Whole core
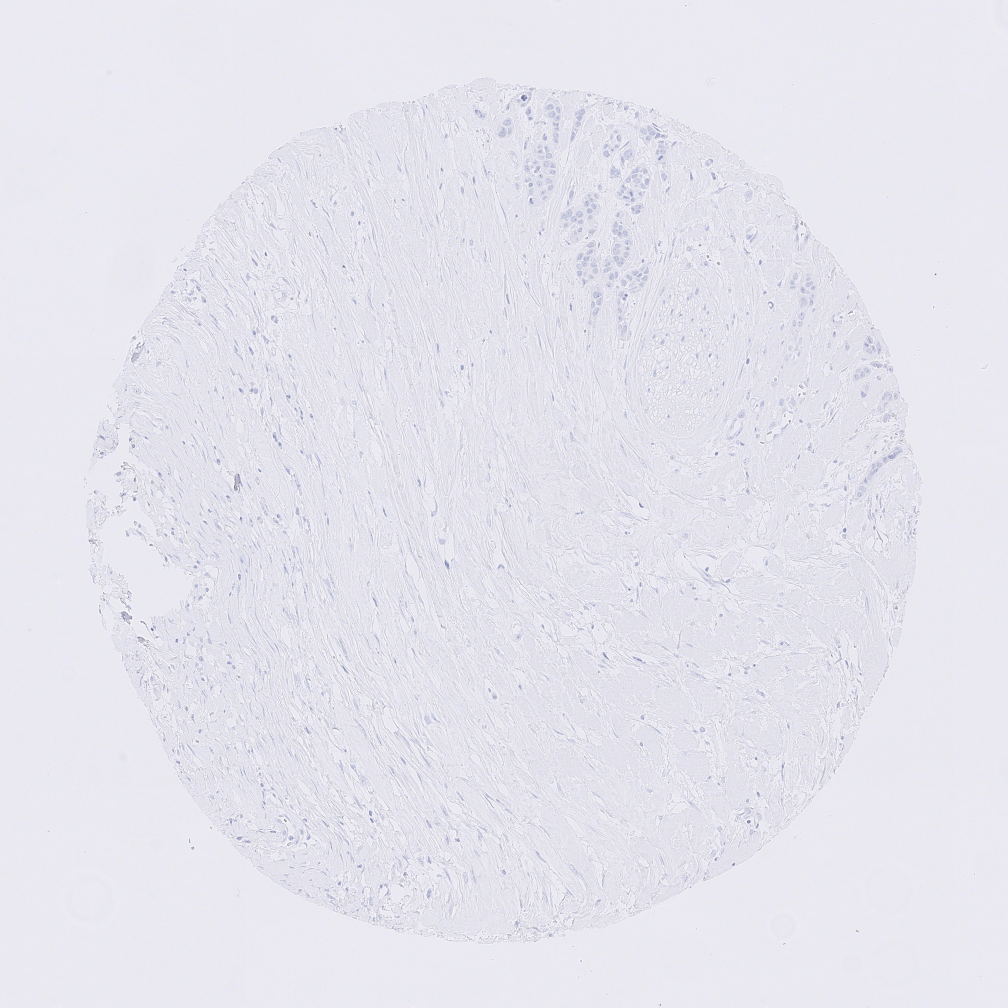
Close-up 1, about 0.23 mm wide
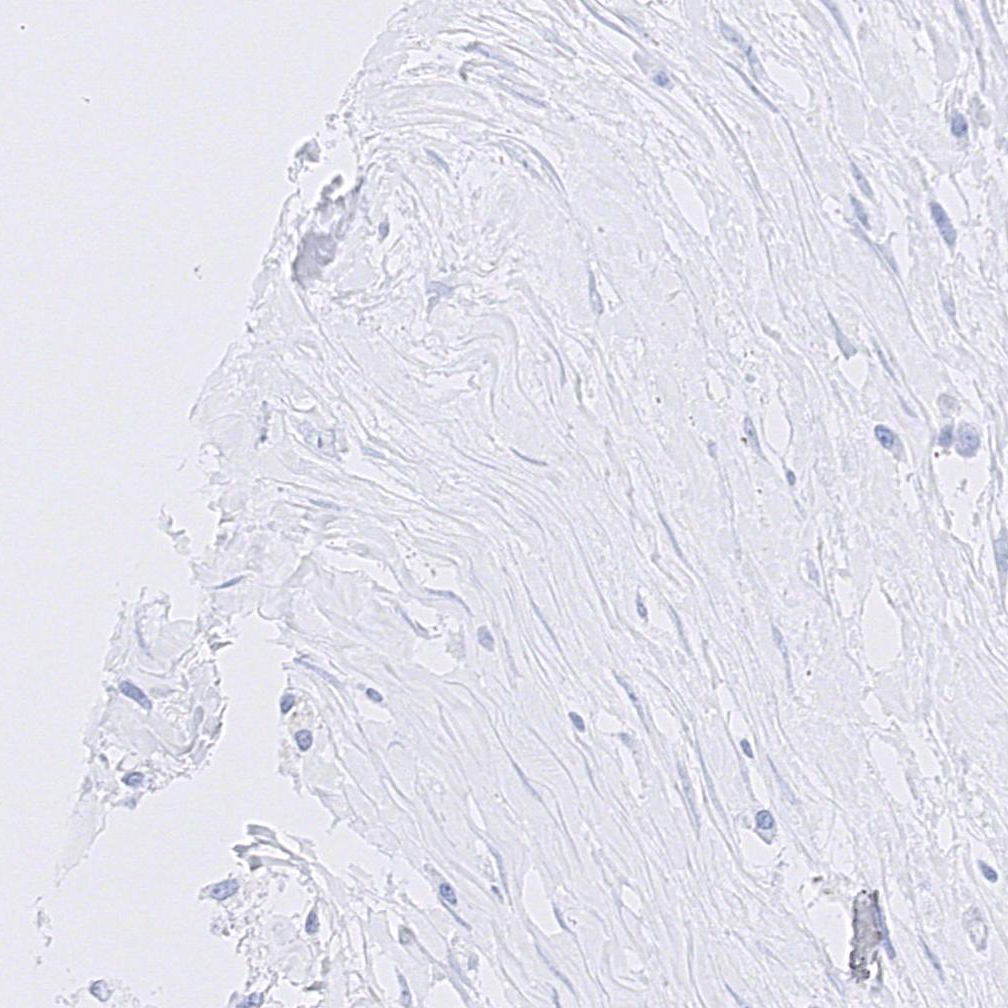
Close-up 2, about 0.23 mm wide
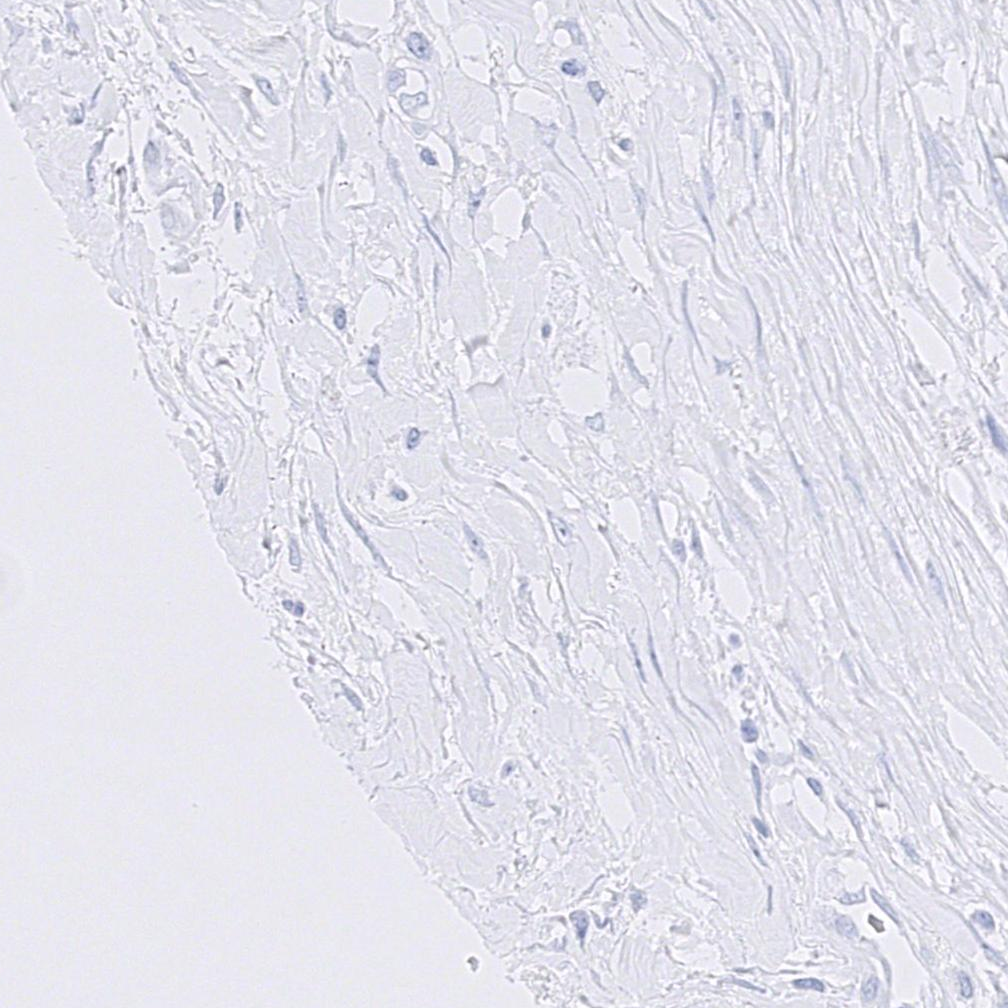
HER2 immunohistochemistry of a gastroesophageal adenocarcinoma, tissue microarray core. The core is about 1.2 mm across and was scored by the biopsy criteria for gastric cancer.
HER2 score: 0 (negative).